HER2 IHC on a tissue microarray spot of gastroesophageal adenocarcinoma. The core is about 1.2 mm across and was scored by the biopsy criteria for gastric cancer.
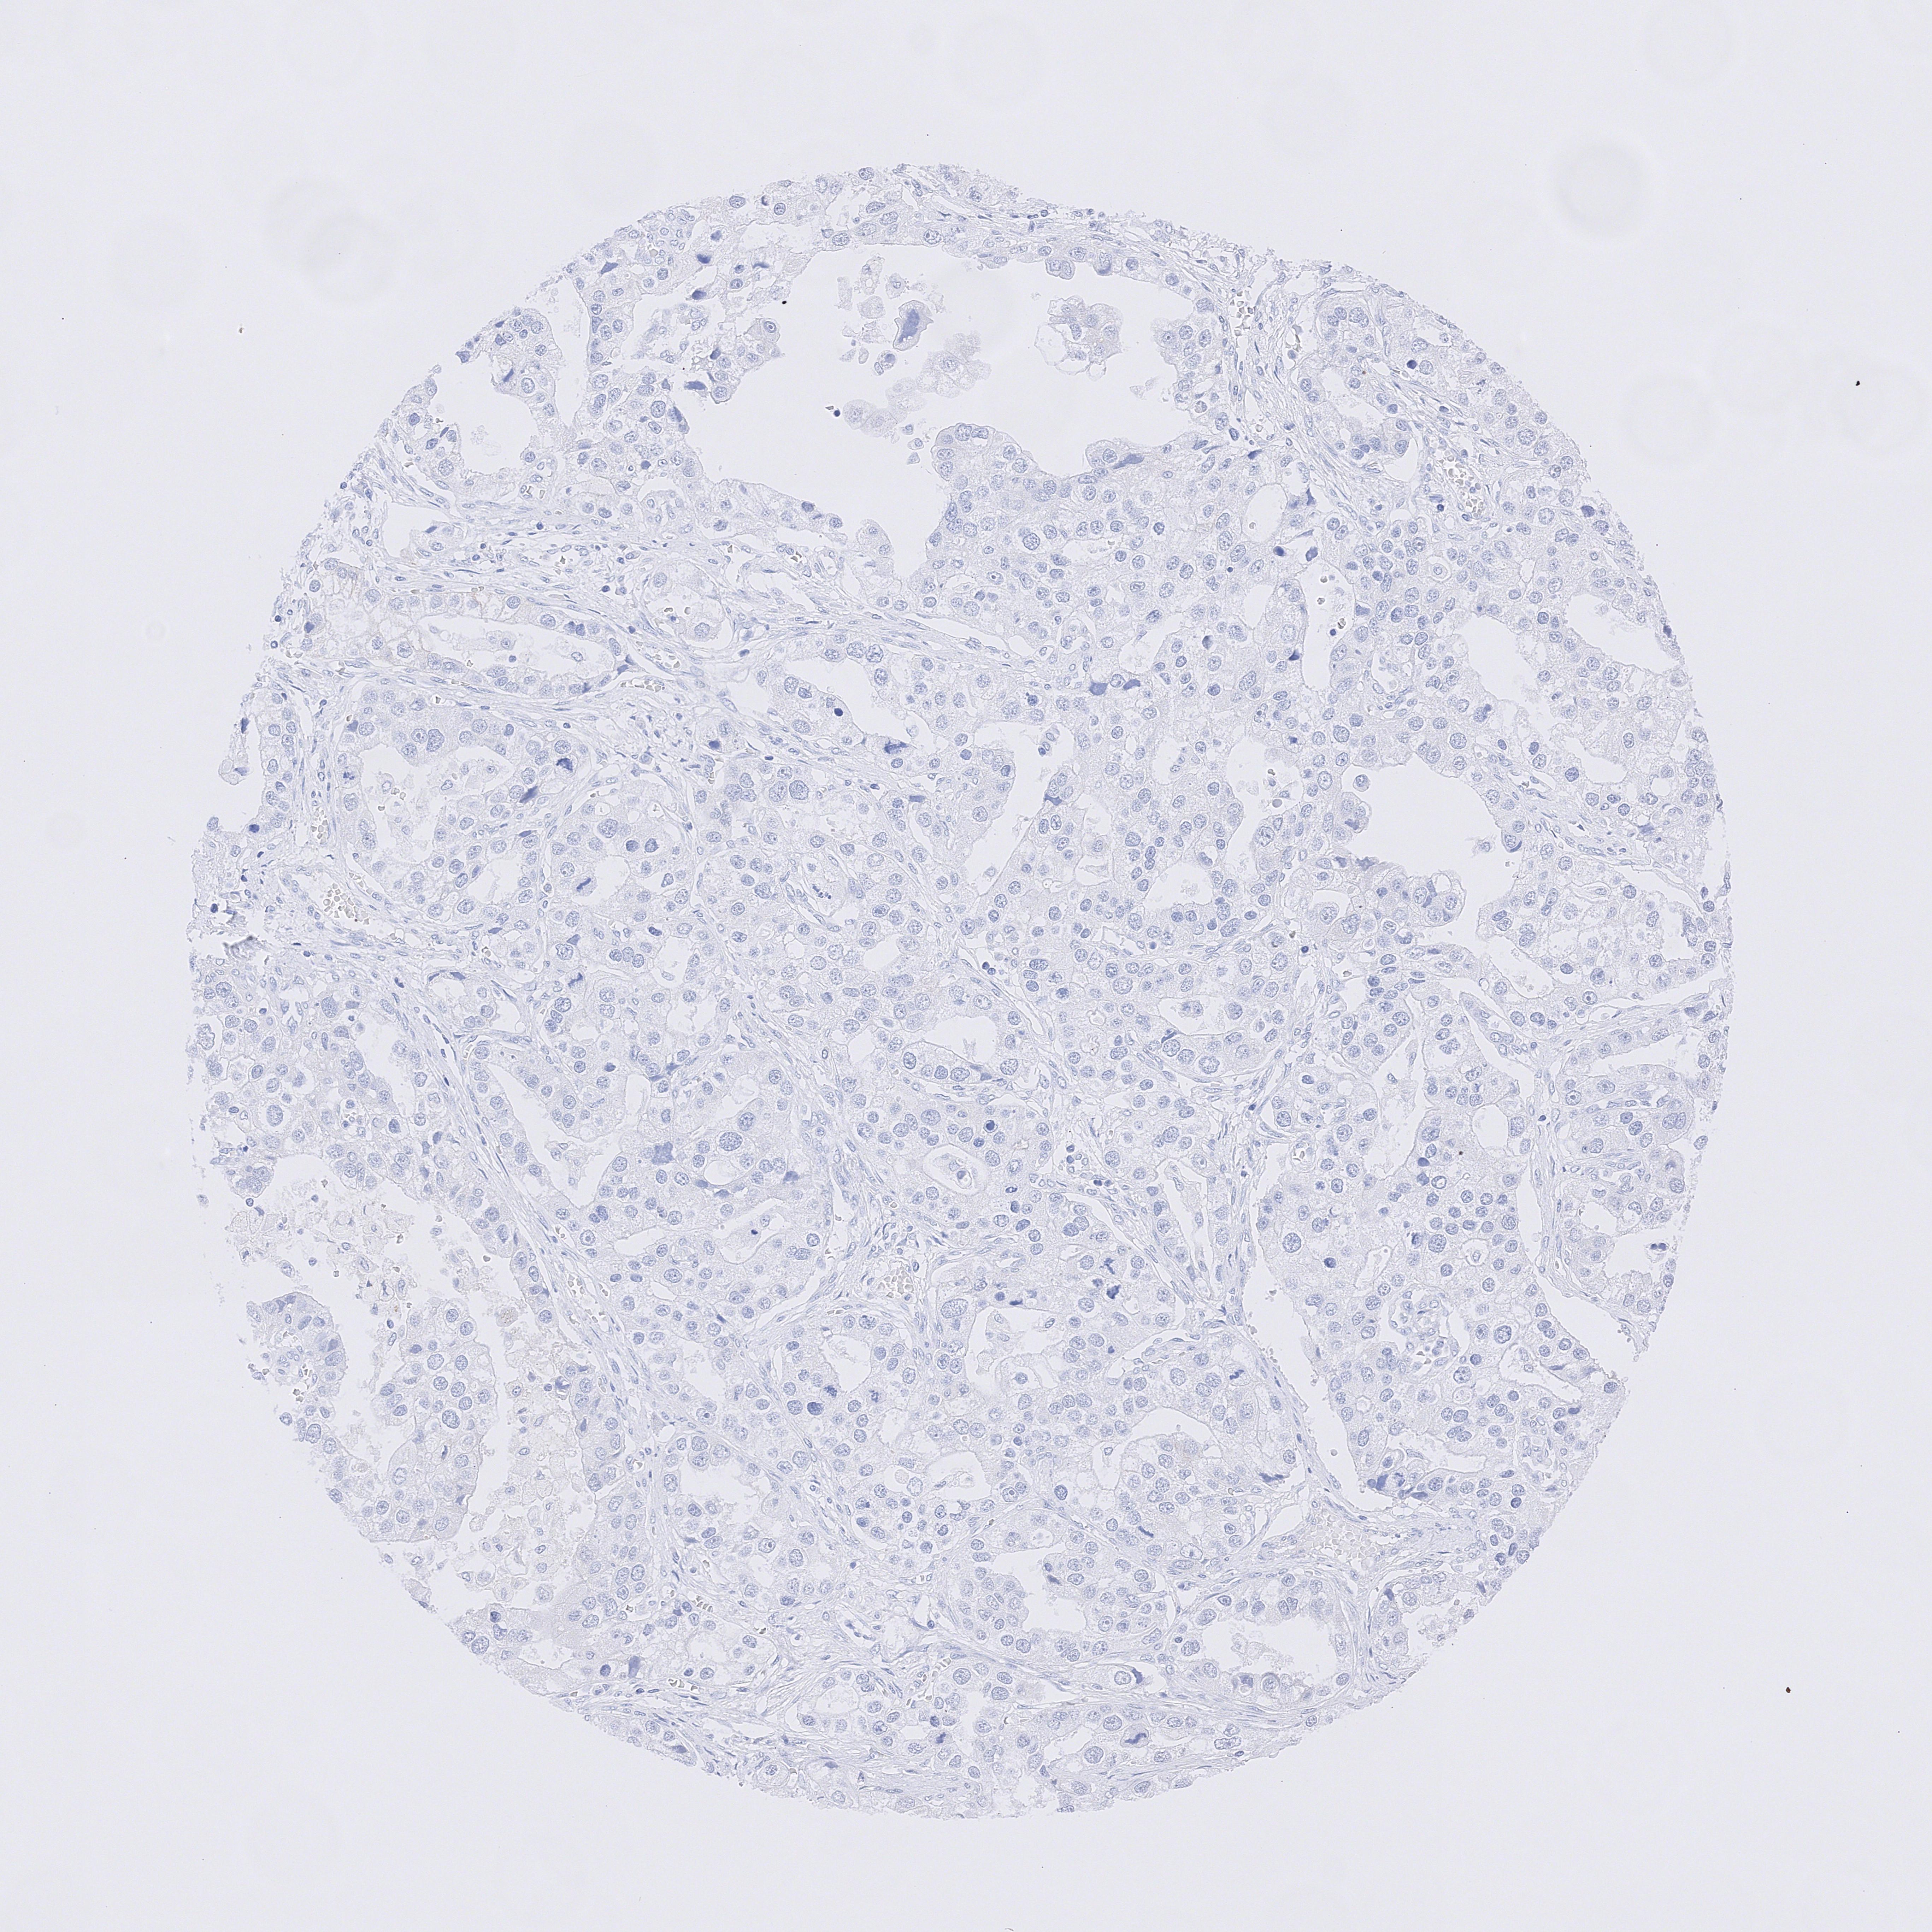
HER2 status: negative.